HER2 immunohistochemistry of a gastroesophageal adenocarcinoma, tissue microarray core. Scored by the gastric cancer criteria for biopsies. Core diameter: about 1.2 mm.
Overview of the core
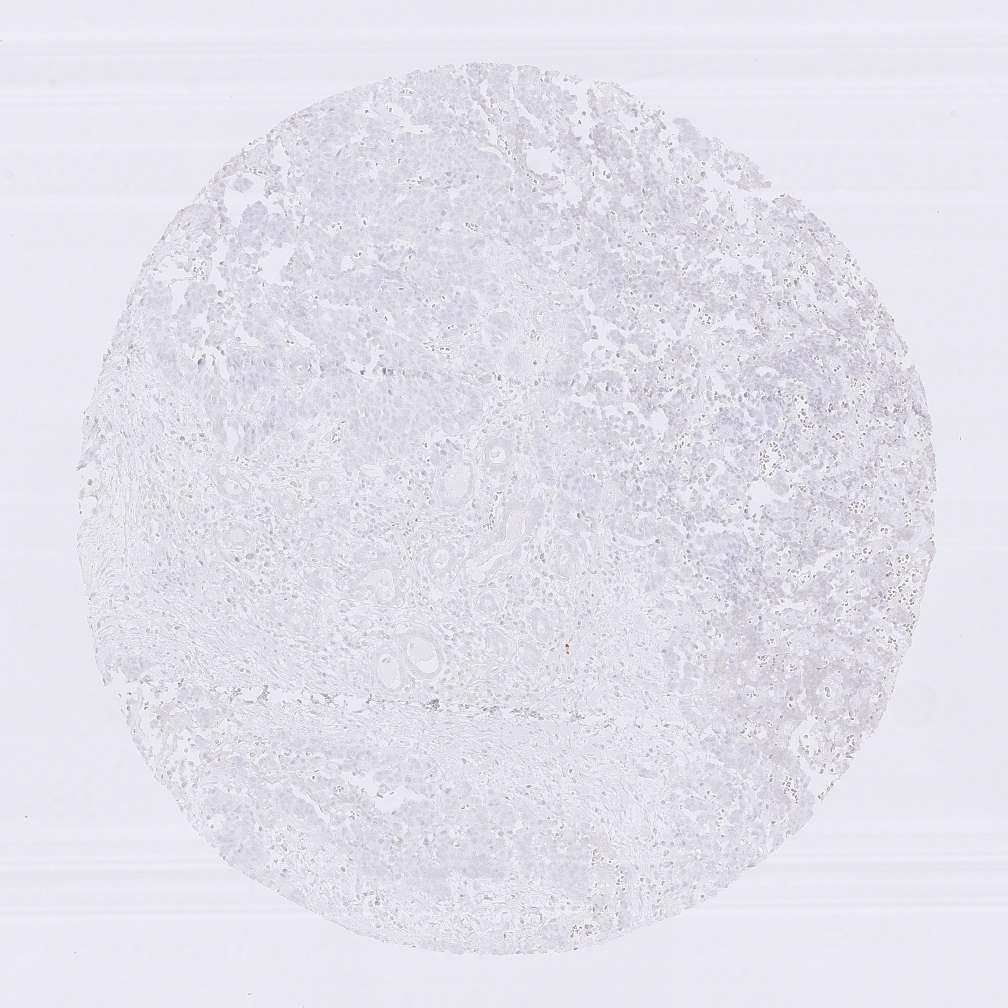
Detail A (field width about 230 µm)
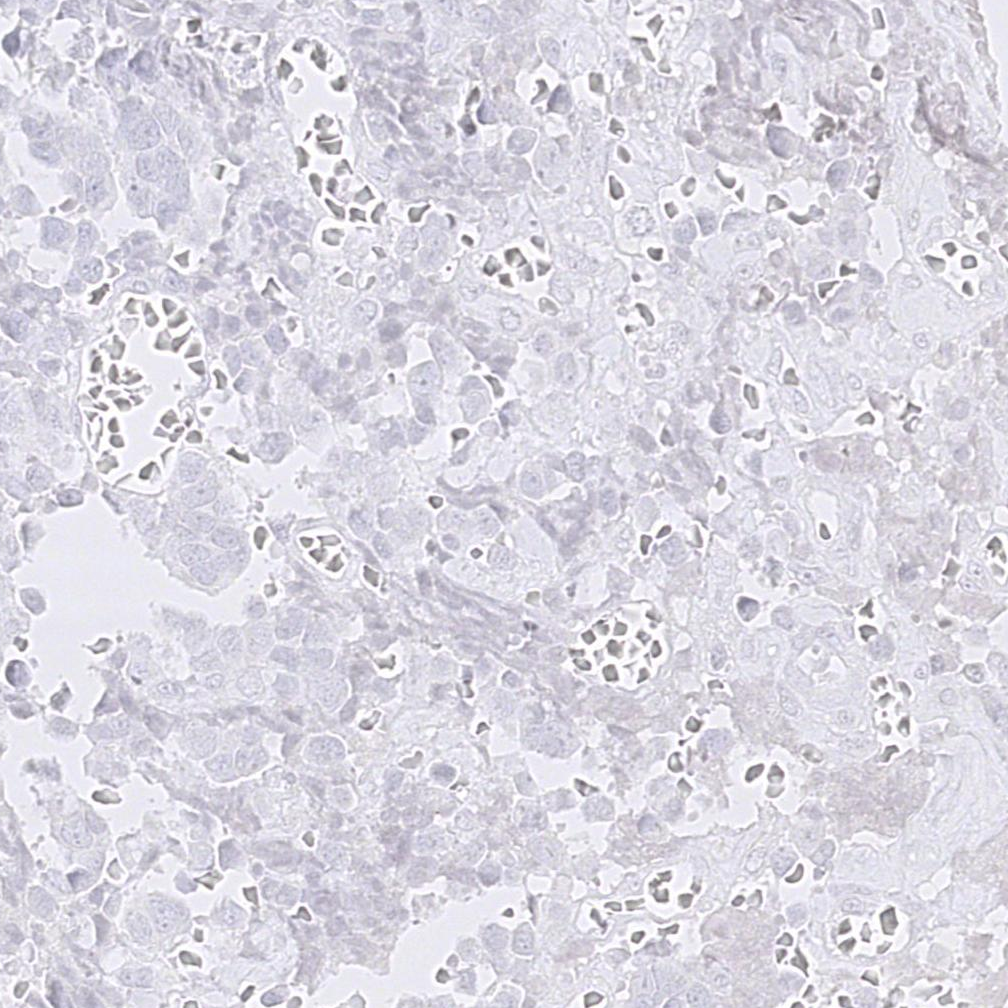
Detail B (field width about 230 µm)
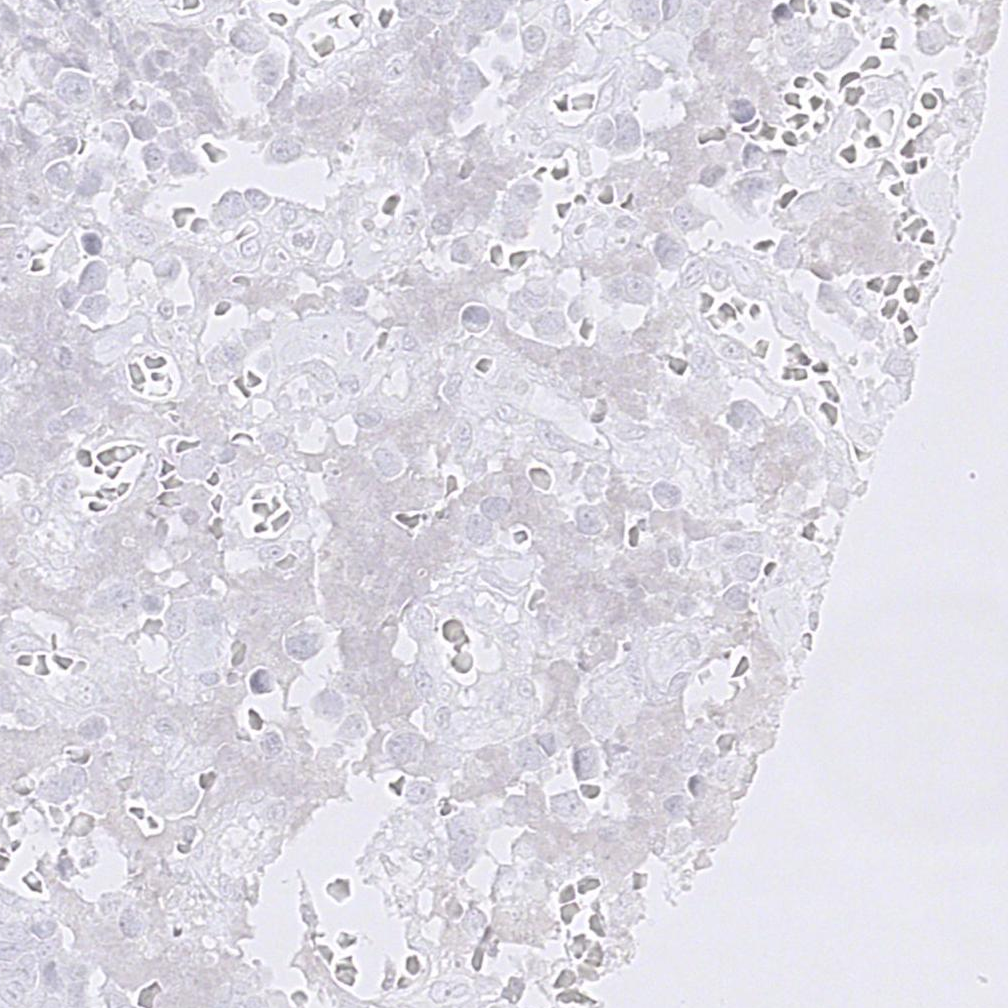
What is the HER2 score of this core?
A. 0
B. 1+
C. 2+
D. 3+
A. 0